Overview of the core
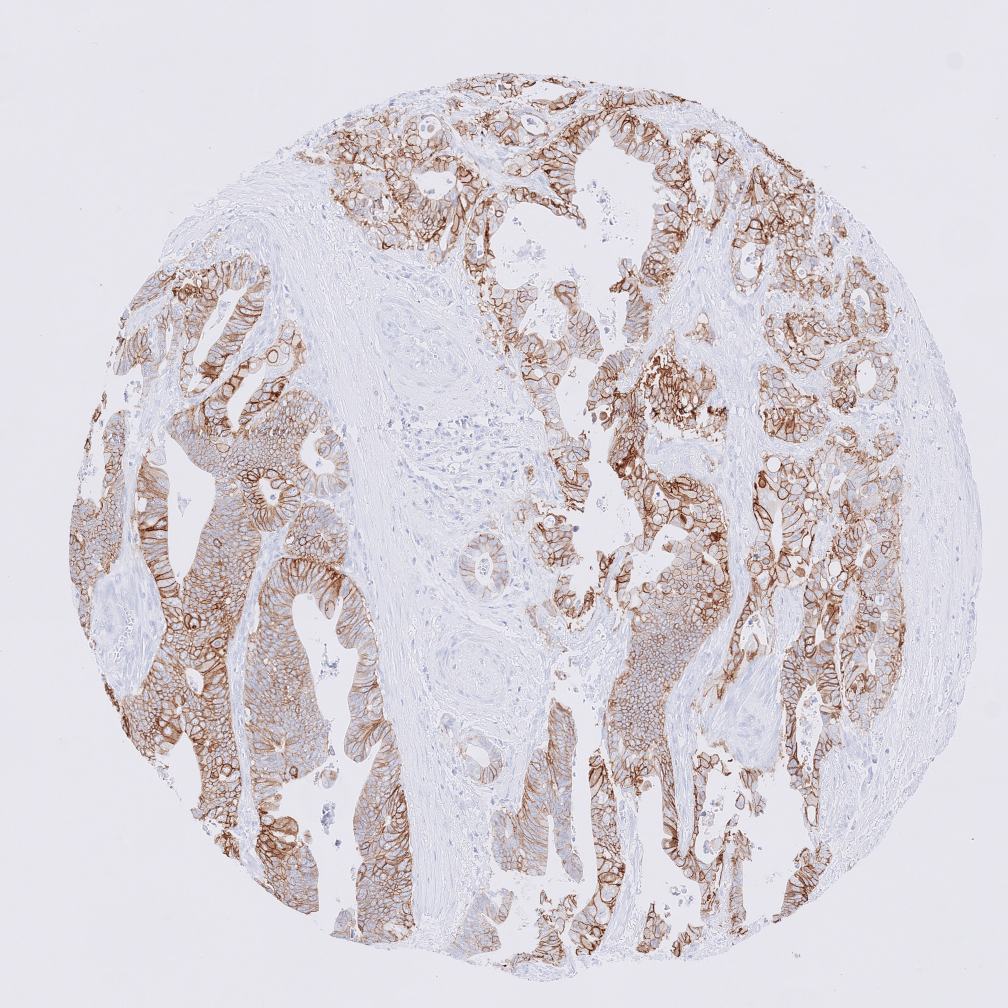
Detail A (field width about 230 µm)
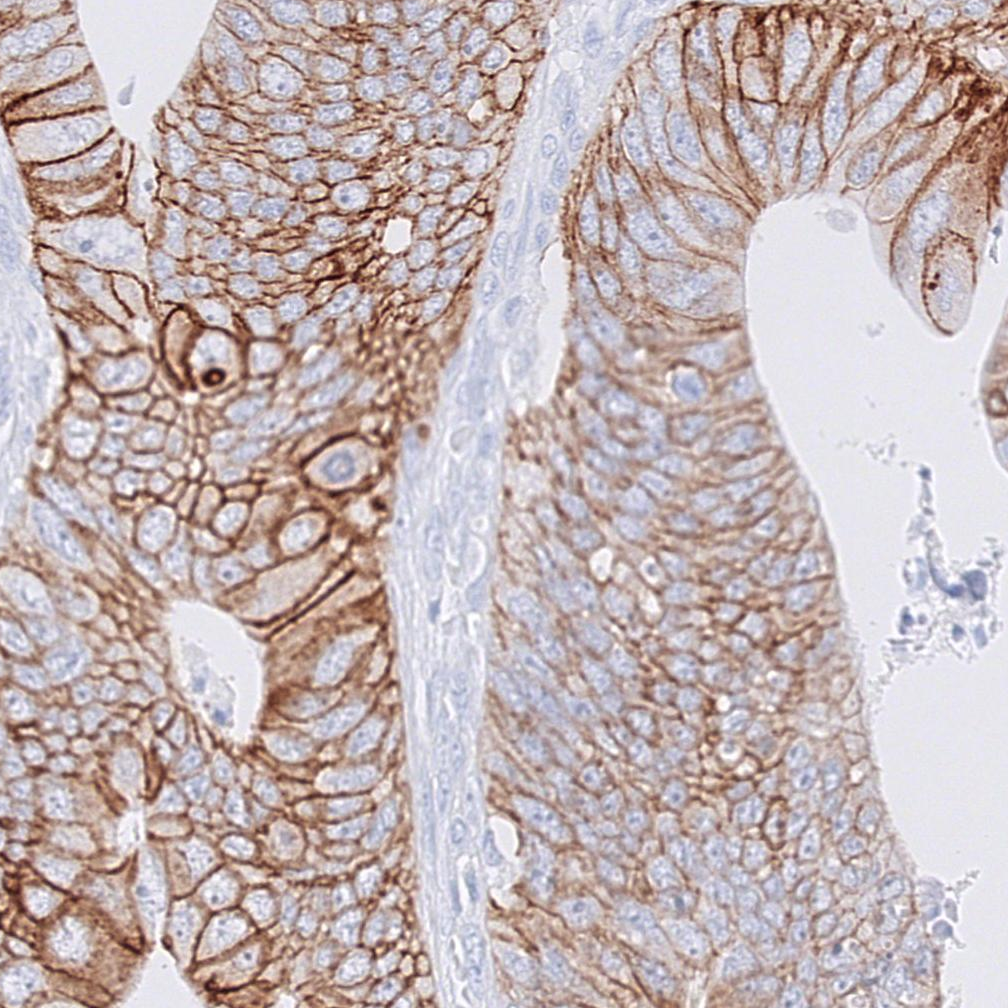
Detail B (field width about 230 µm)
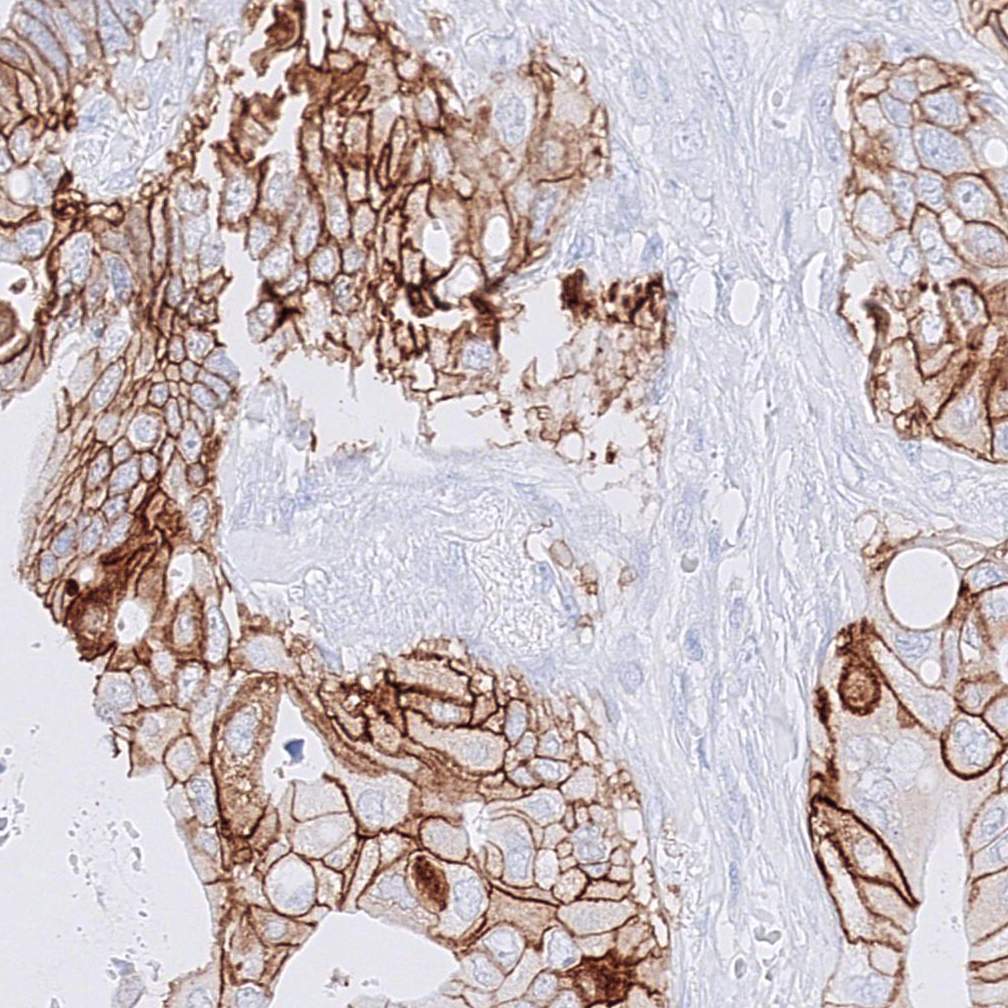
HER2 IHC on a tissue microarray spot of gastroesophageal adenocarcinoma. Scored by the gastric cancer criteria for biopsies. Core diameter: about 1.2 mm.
HER2 score: 3+
Interpretation: positive